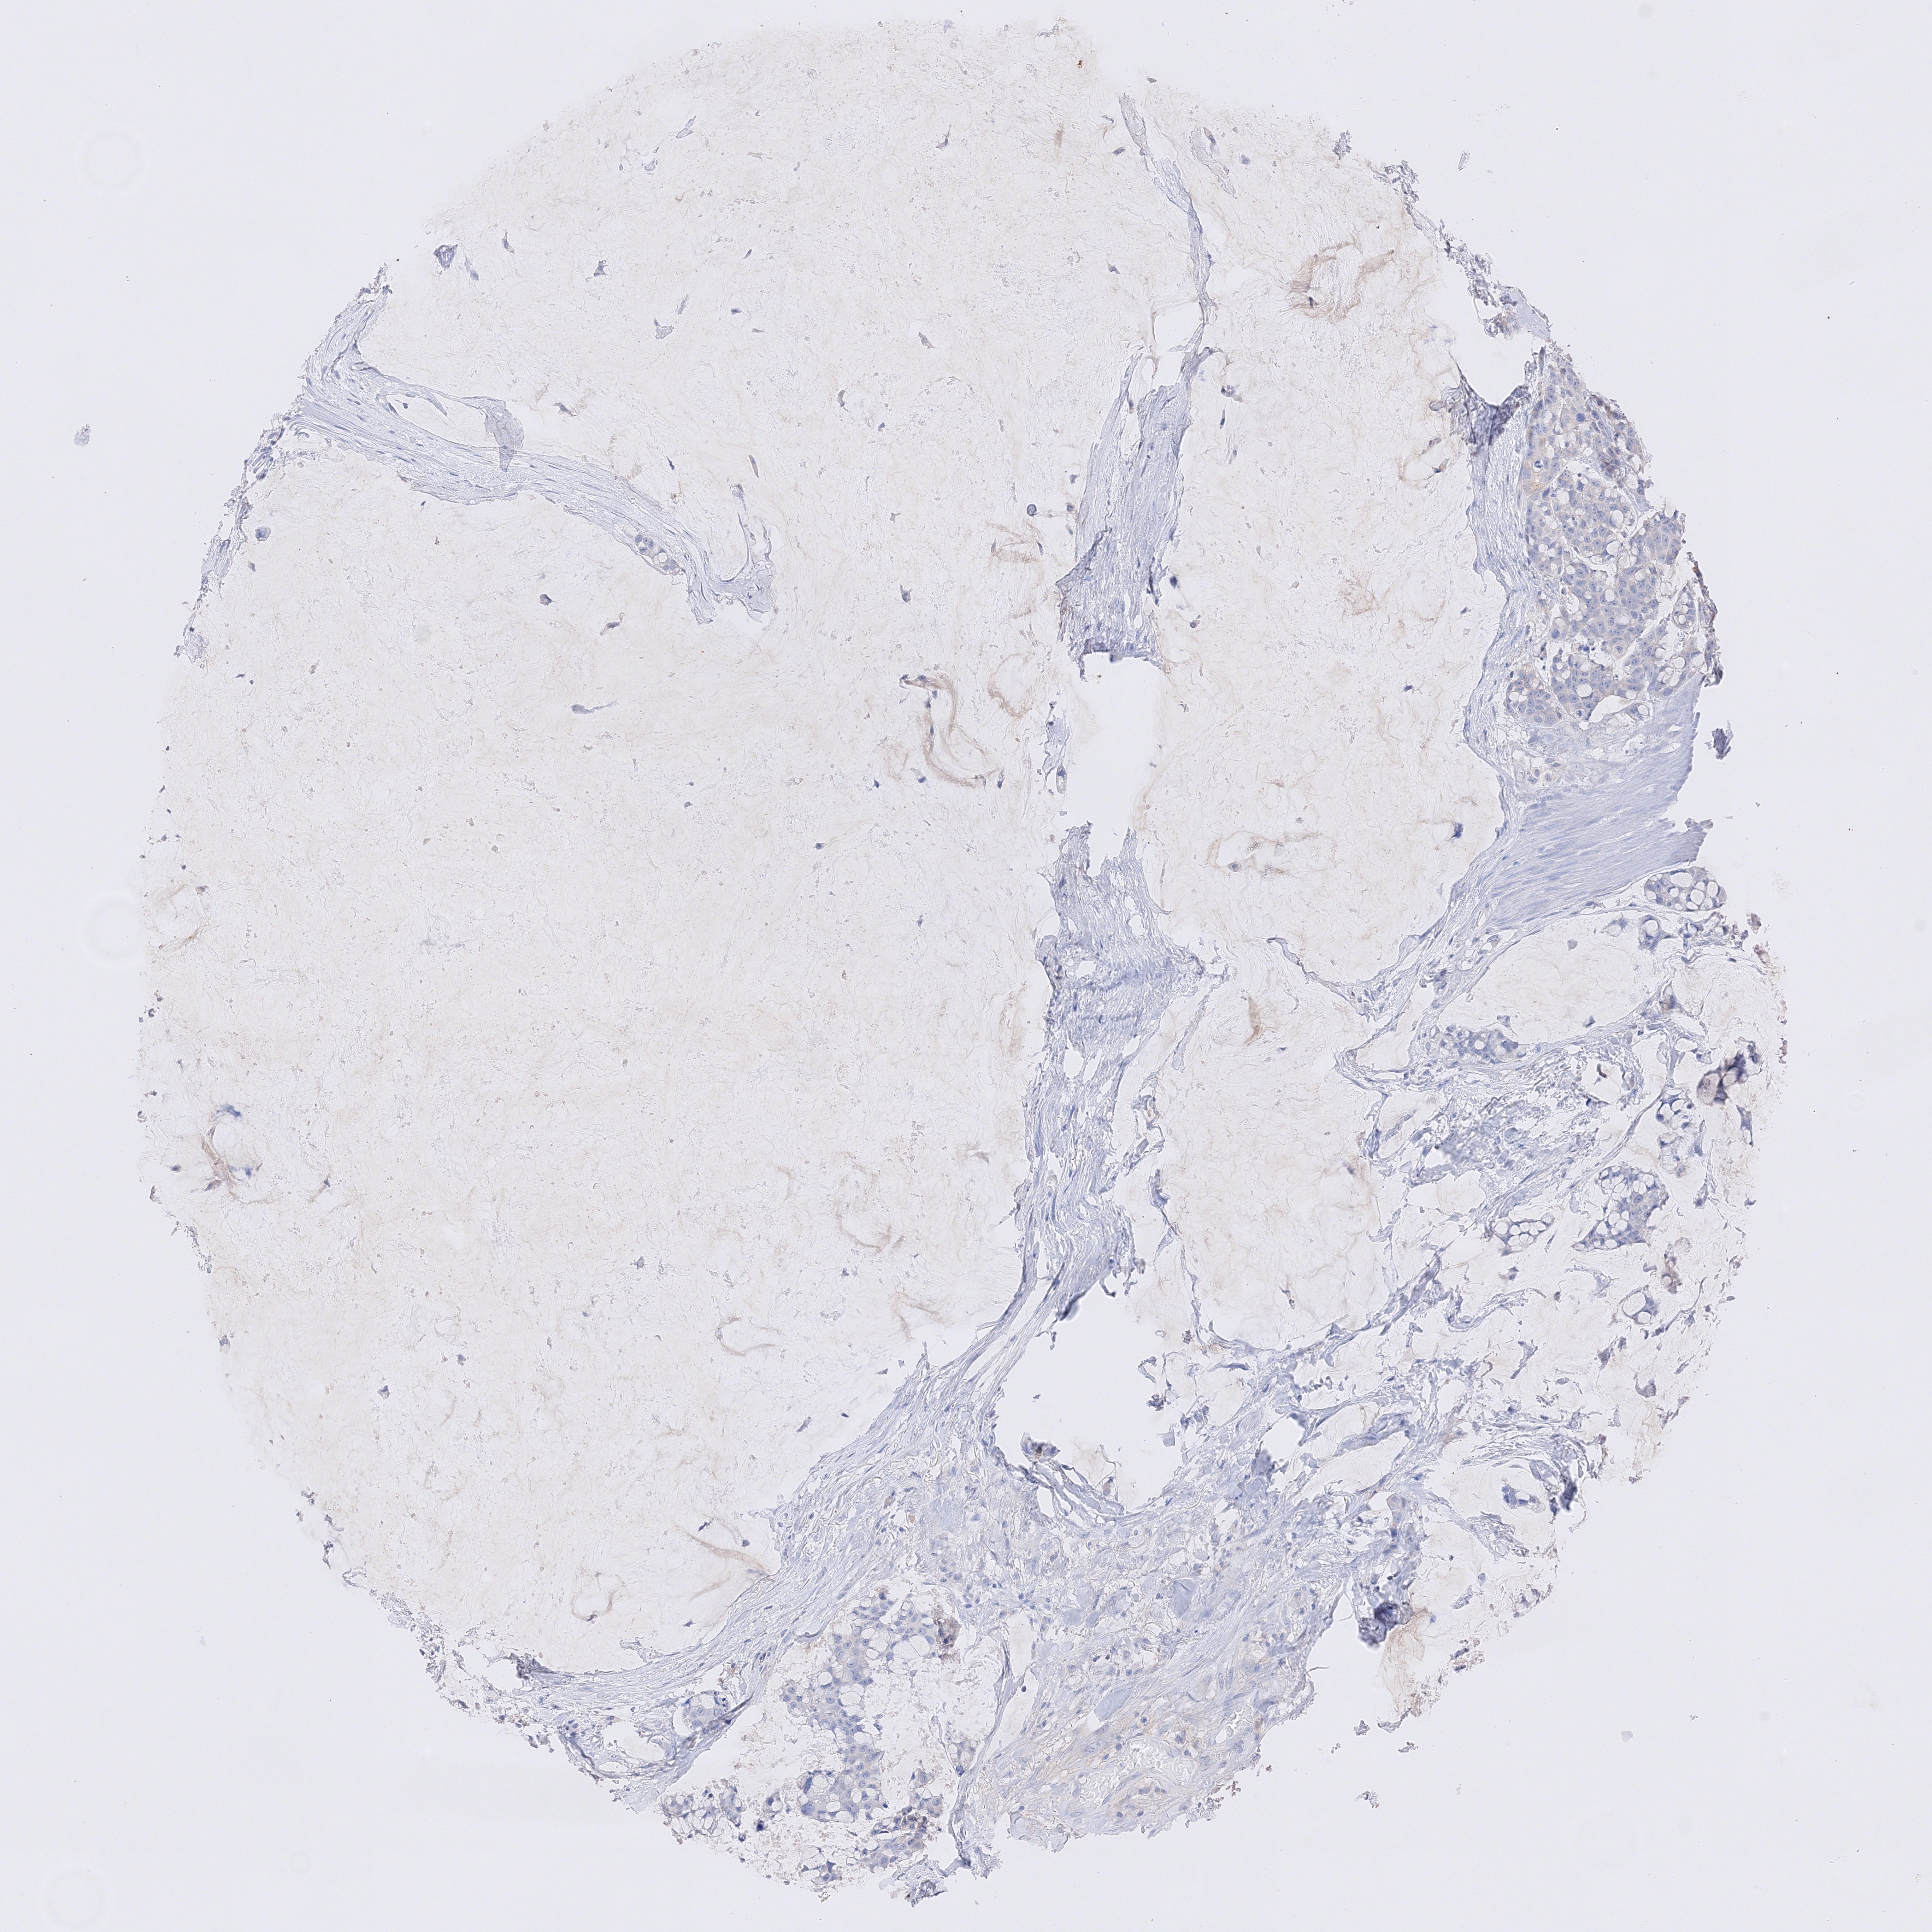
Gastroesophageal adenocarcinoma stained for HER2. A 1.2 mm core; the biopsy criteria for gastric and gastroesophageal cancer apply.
This core's HER2 status is negative.